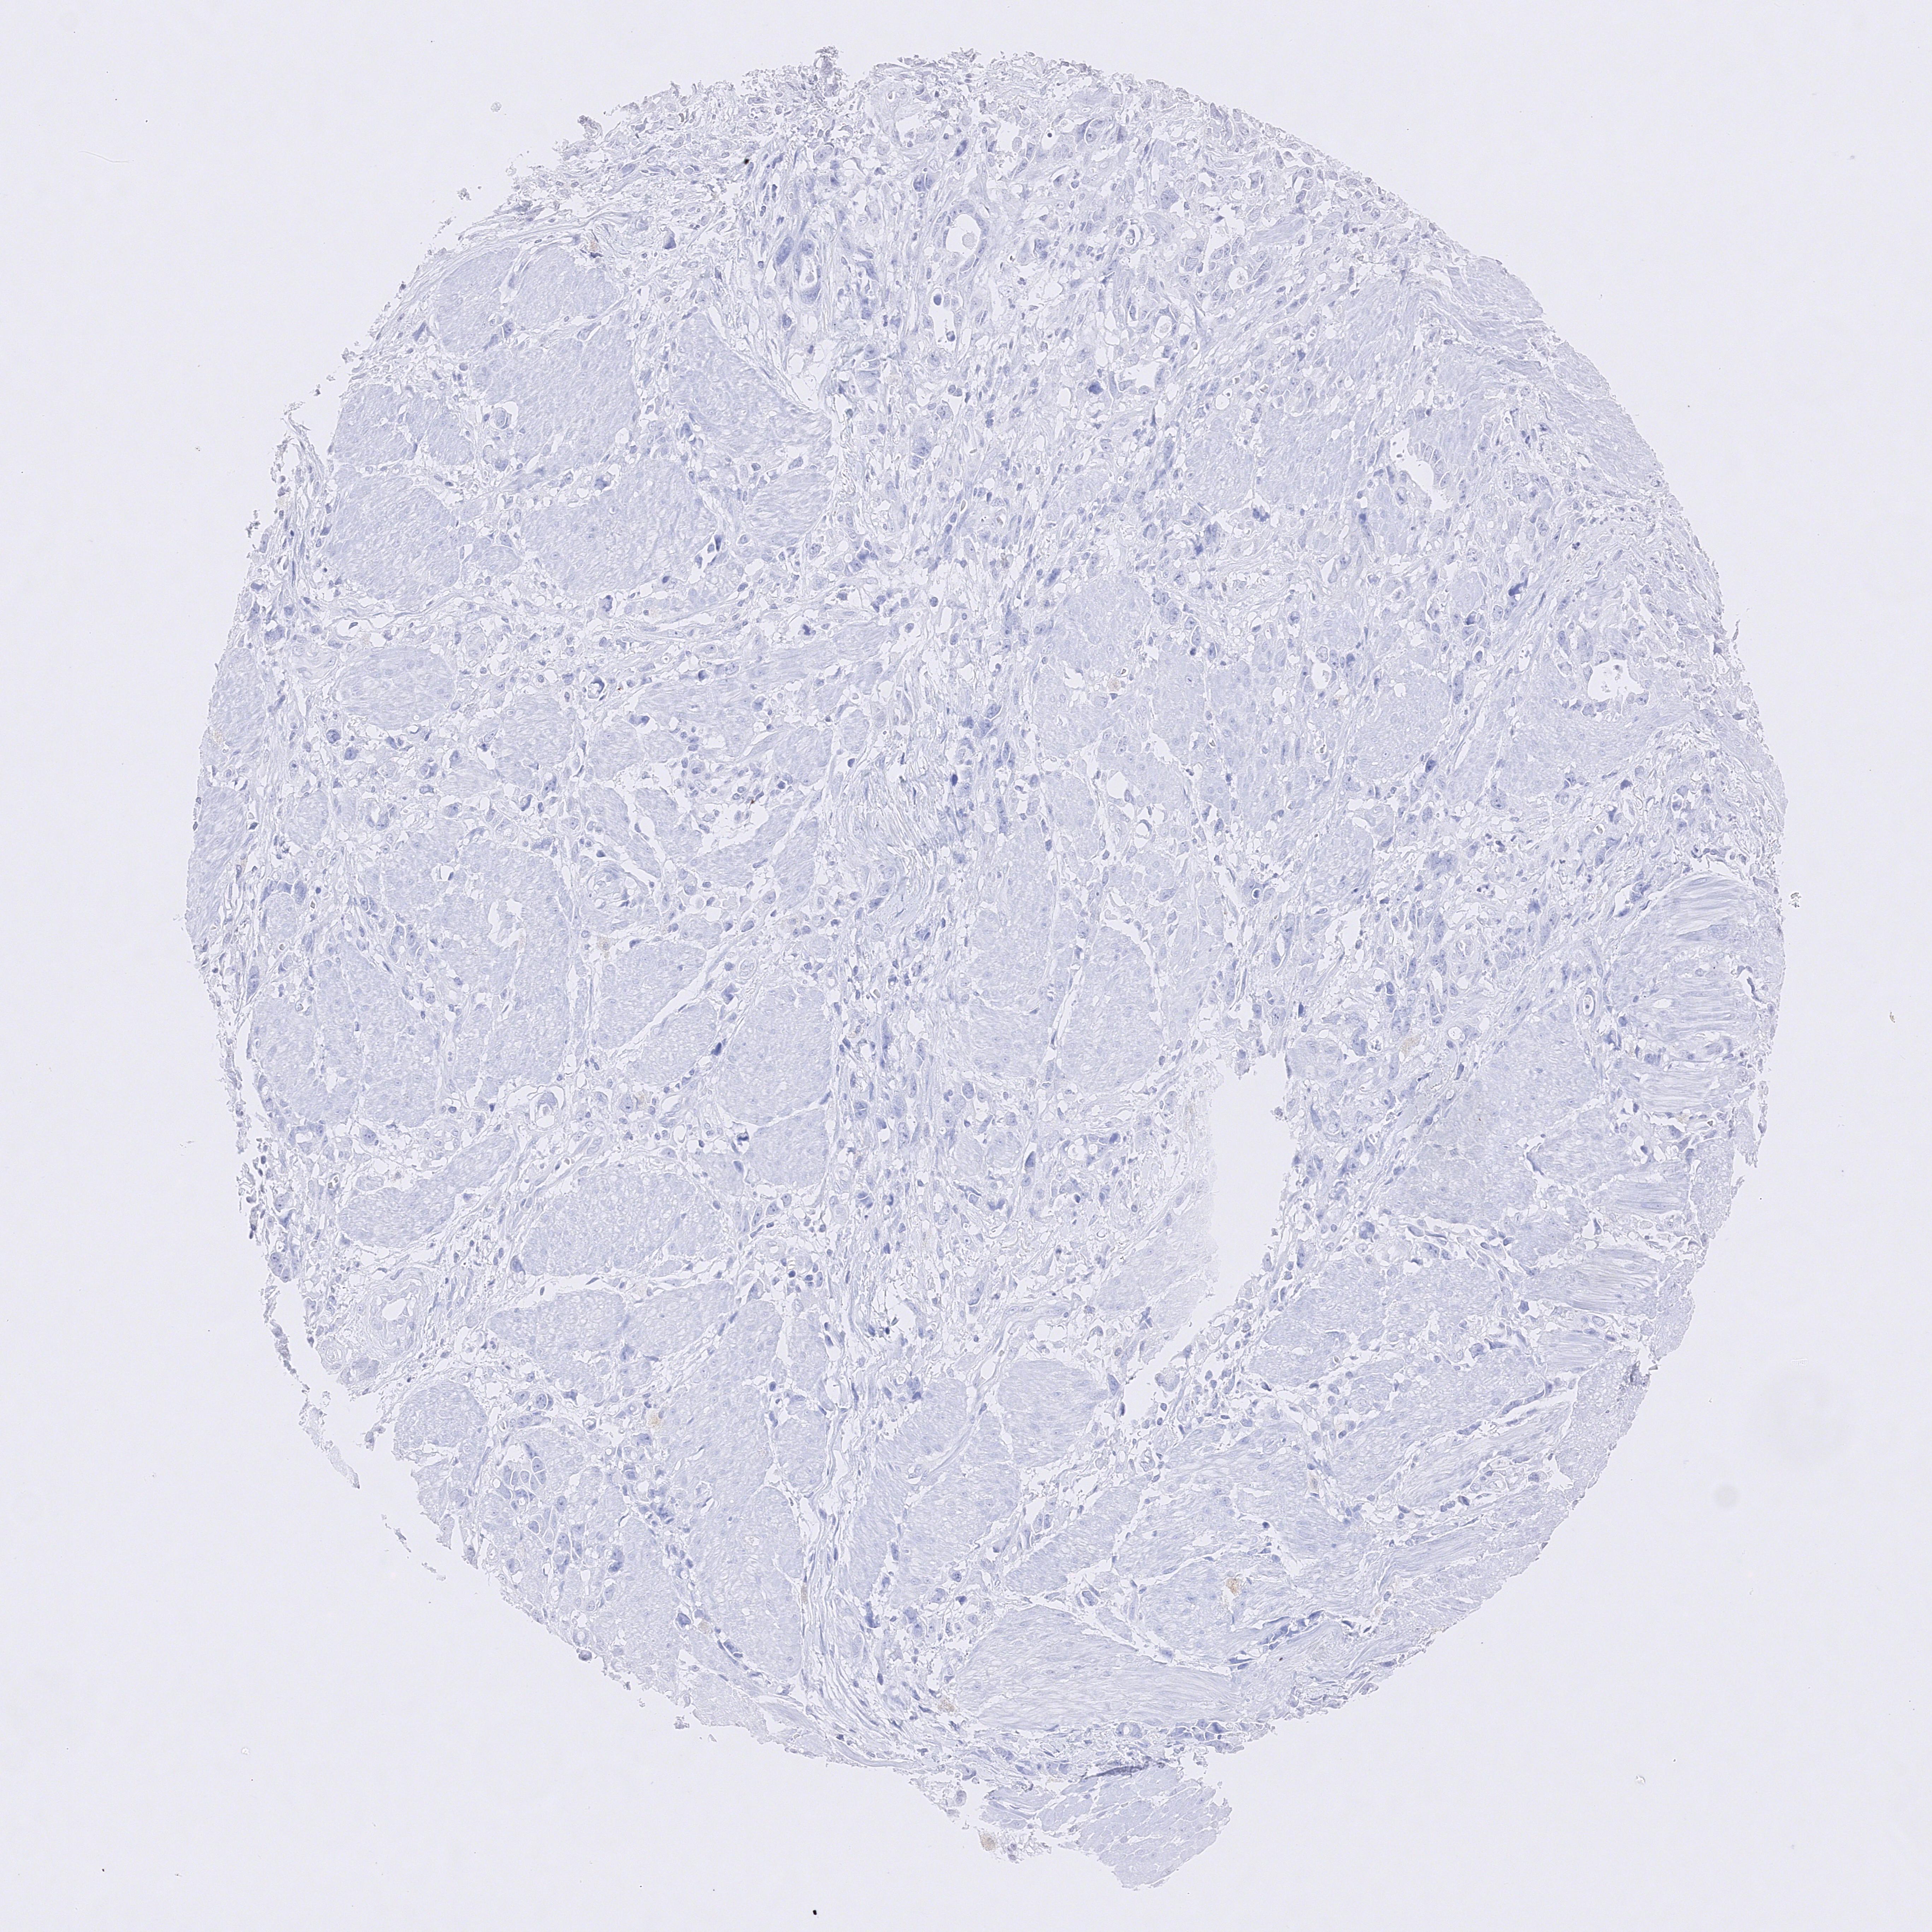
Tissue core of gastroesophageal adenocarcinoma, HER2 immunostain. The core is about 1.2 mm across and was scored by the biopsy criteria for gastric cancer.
IHC score: 0
Interpretation: negative